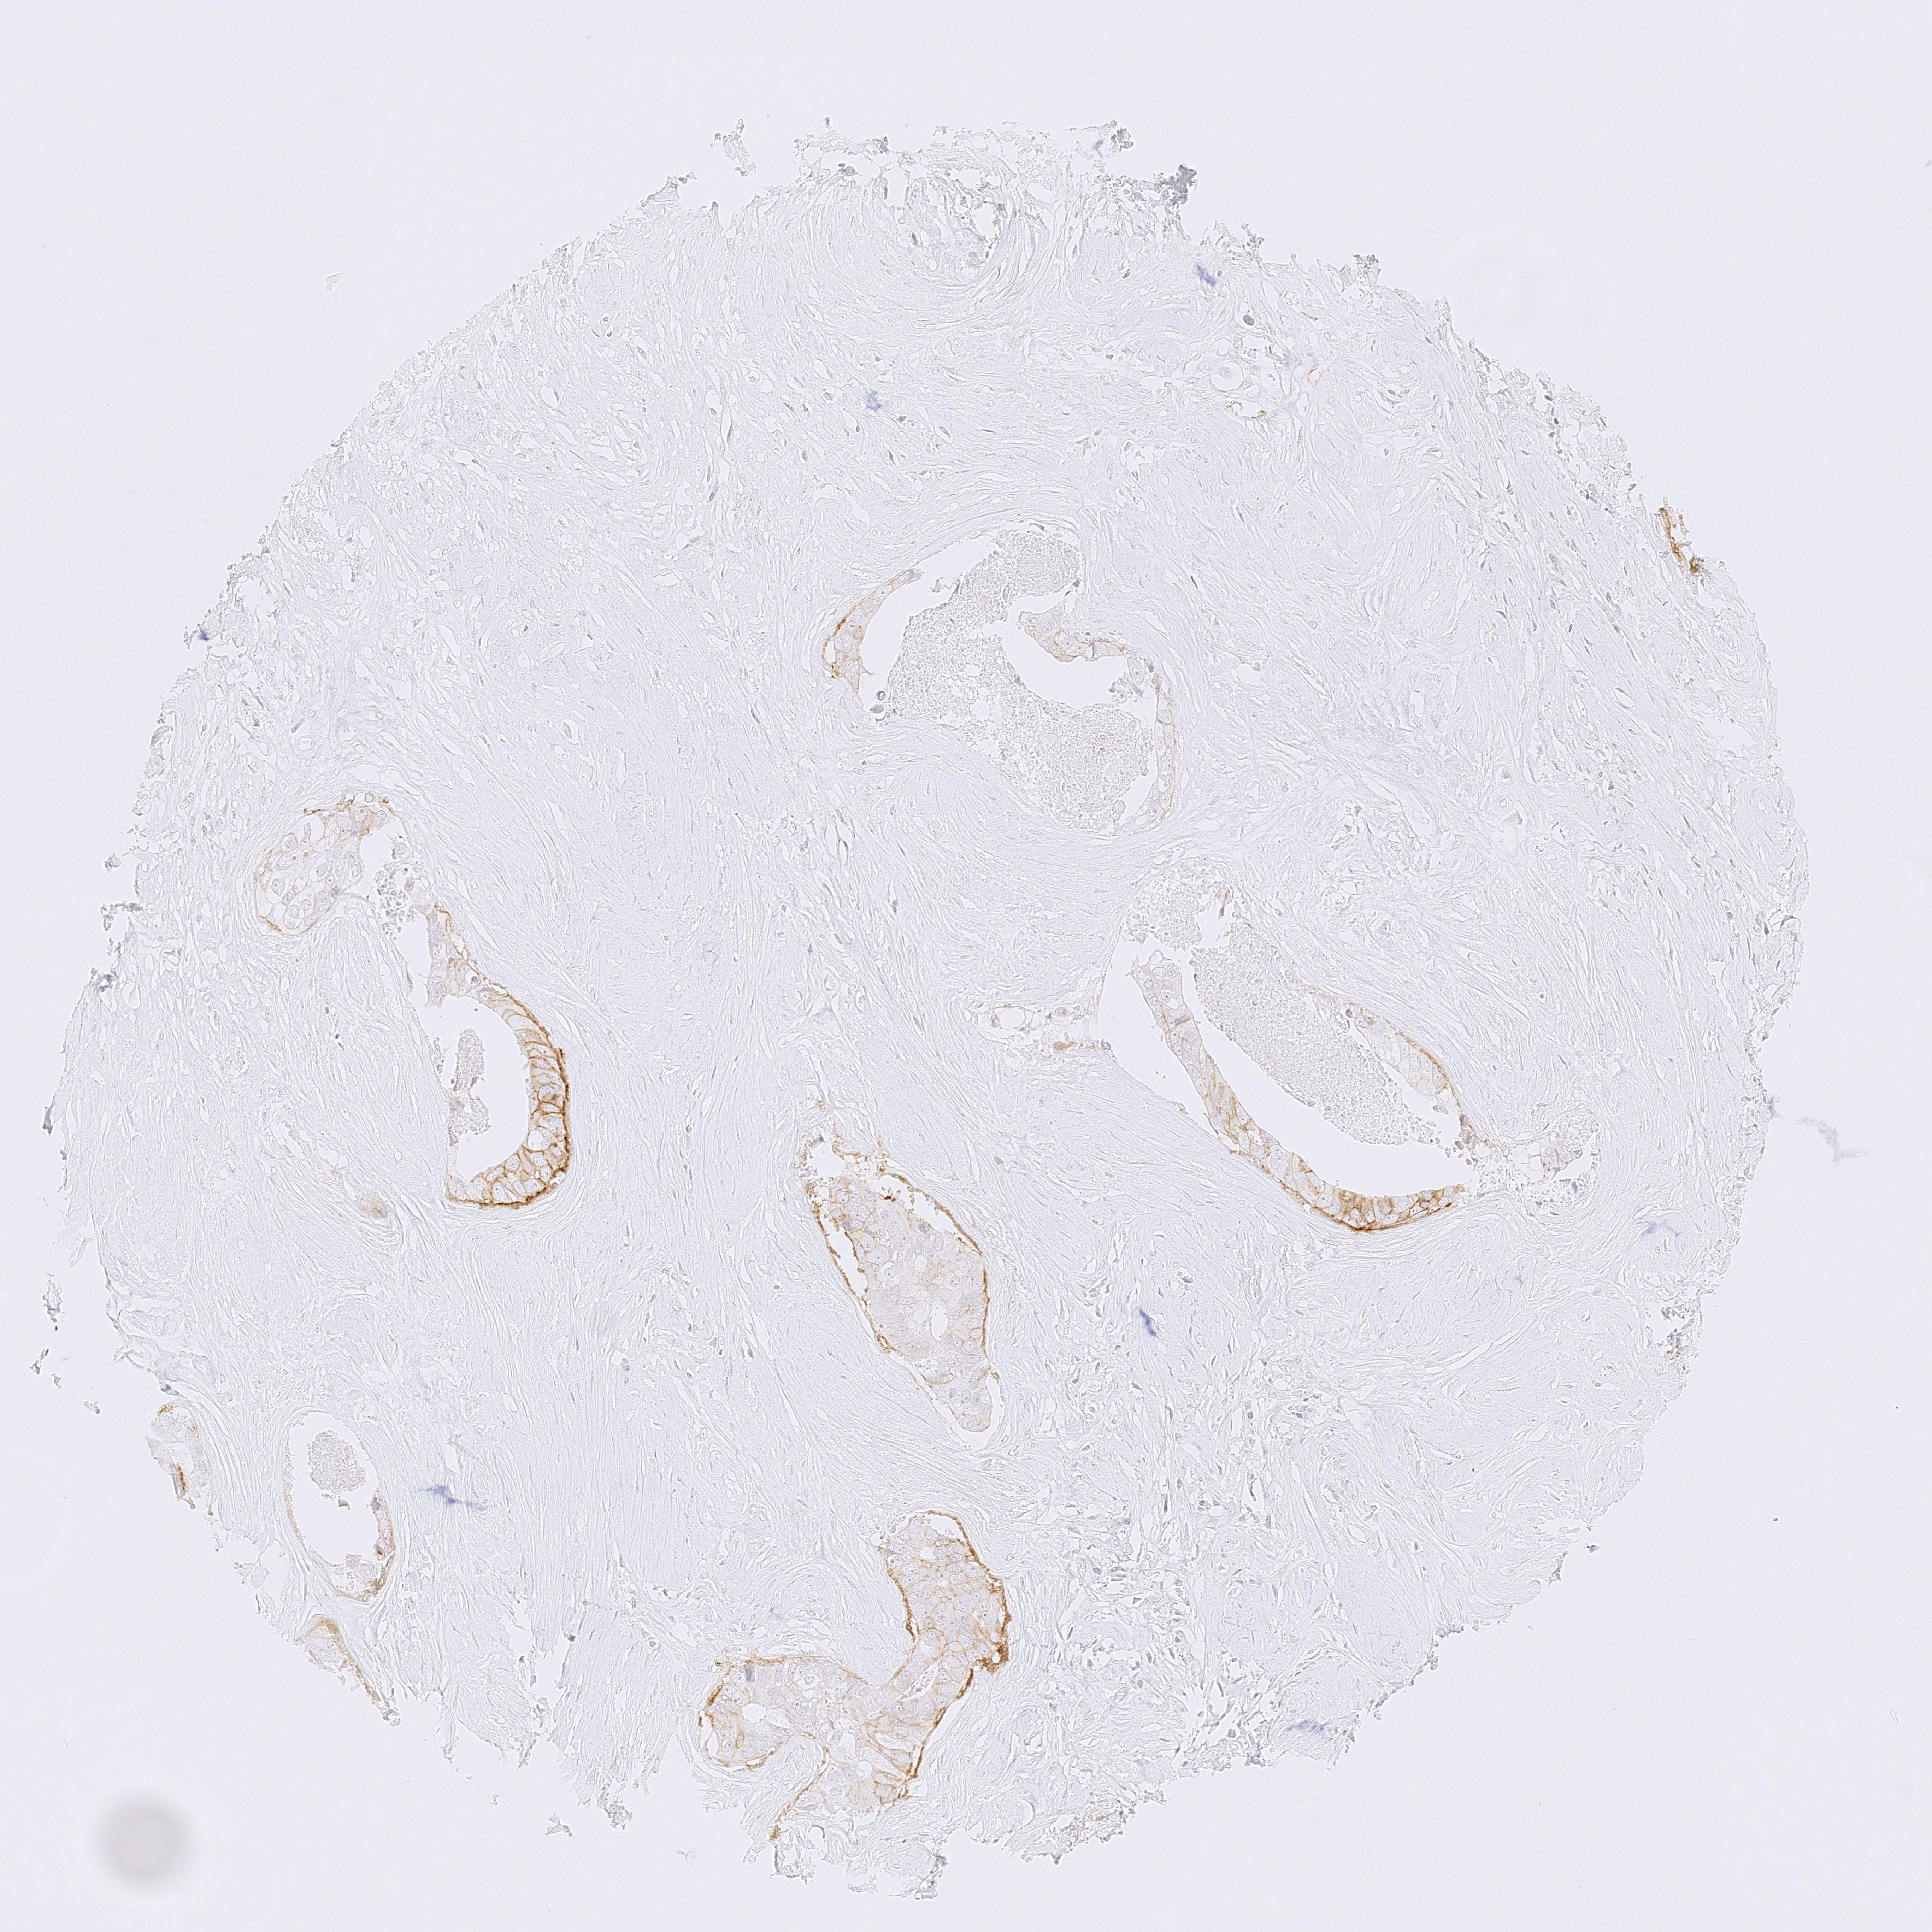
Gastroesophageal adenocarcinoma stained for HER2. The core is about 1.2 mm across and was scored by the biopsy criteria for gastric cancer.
Equivocal for HER2 by immunohistochemistry (score 2+).
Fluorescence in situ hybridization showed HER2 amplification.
The final HER2 status is positive.